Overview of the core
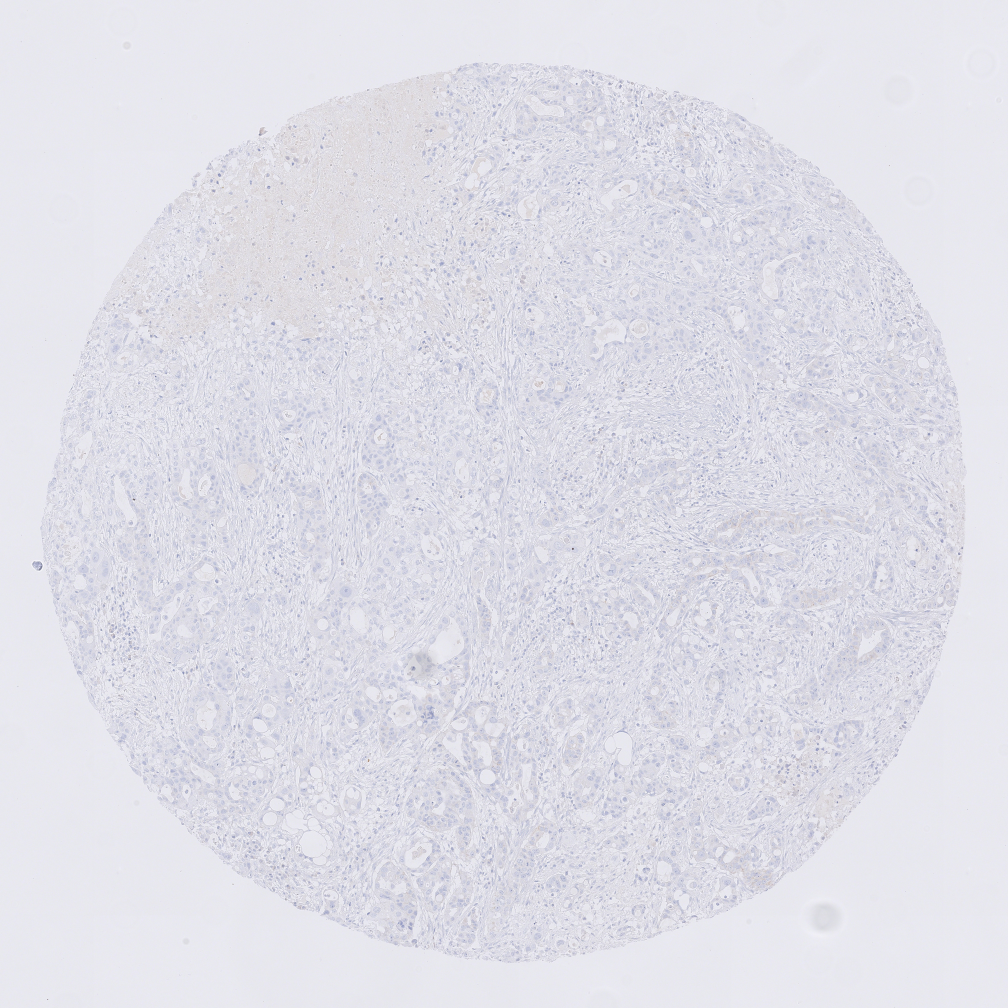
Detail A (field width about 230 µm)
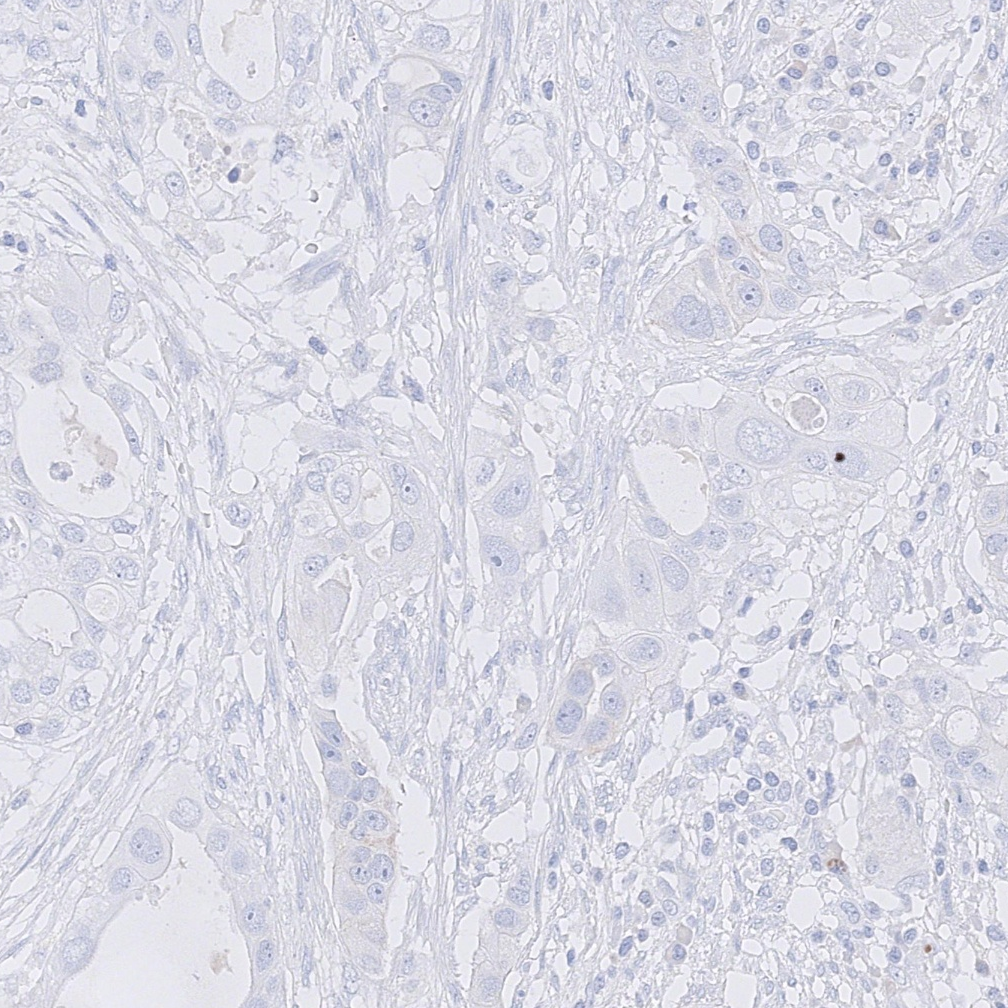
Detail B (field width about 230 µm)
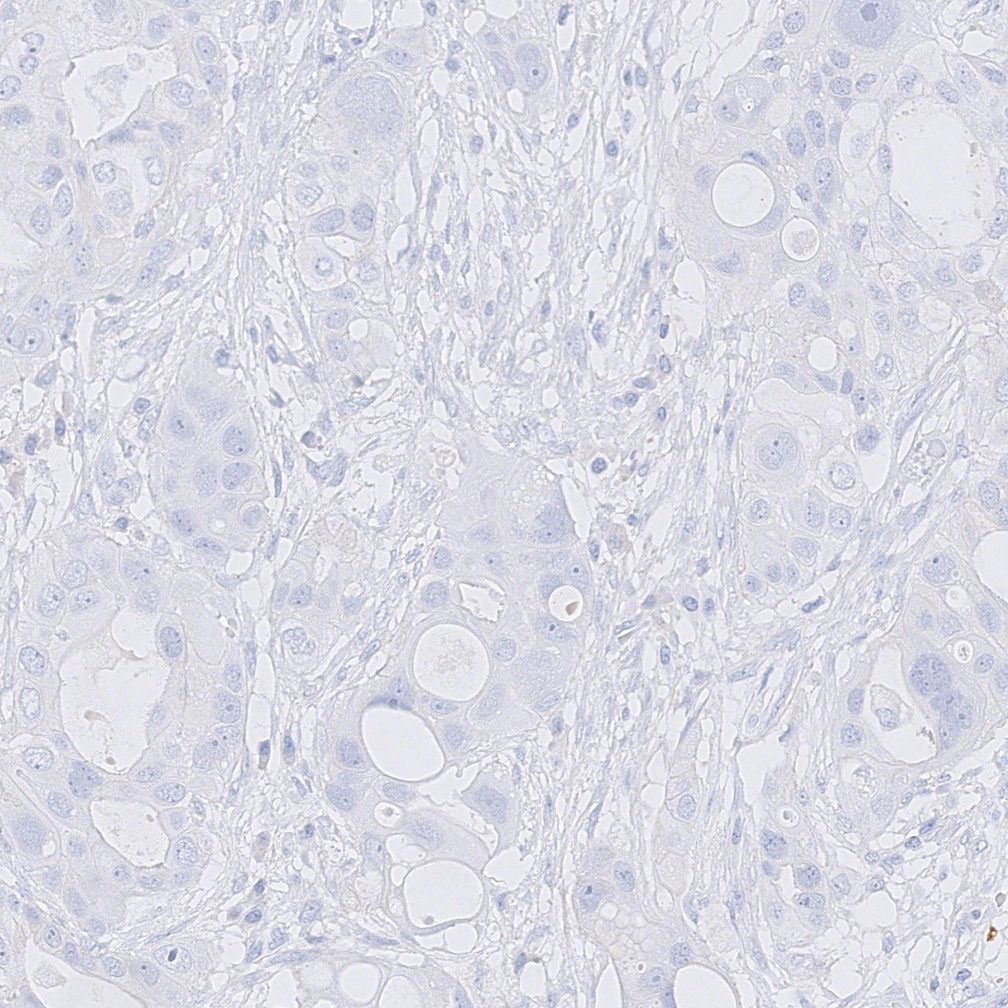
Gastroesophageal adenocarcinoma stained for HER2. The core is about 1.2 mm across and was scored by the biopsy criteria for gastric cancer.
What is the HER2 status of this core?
The core is HER2-negative.